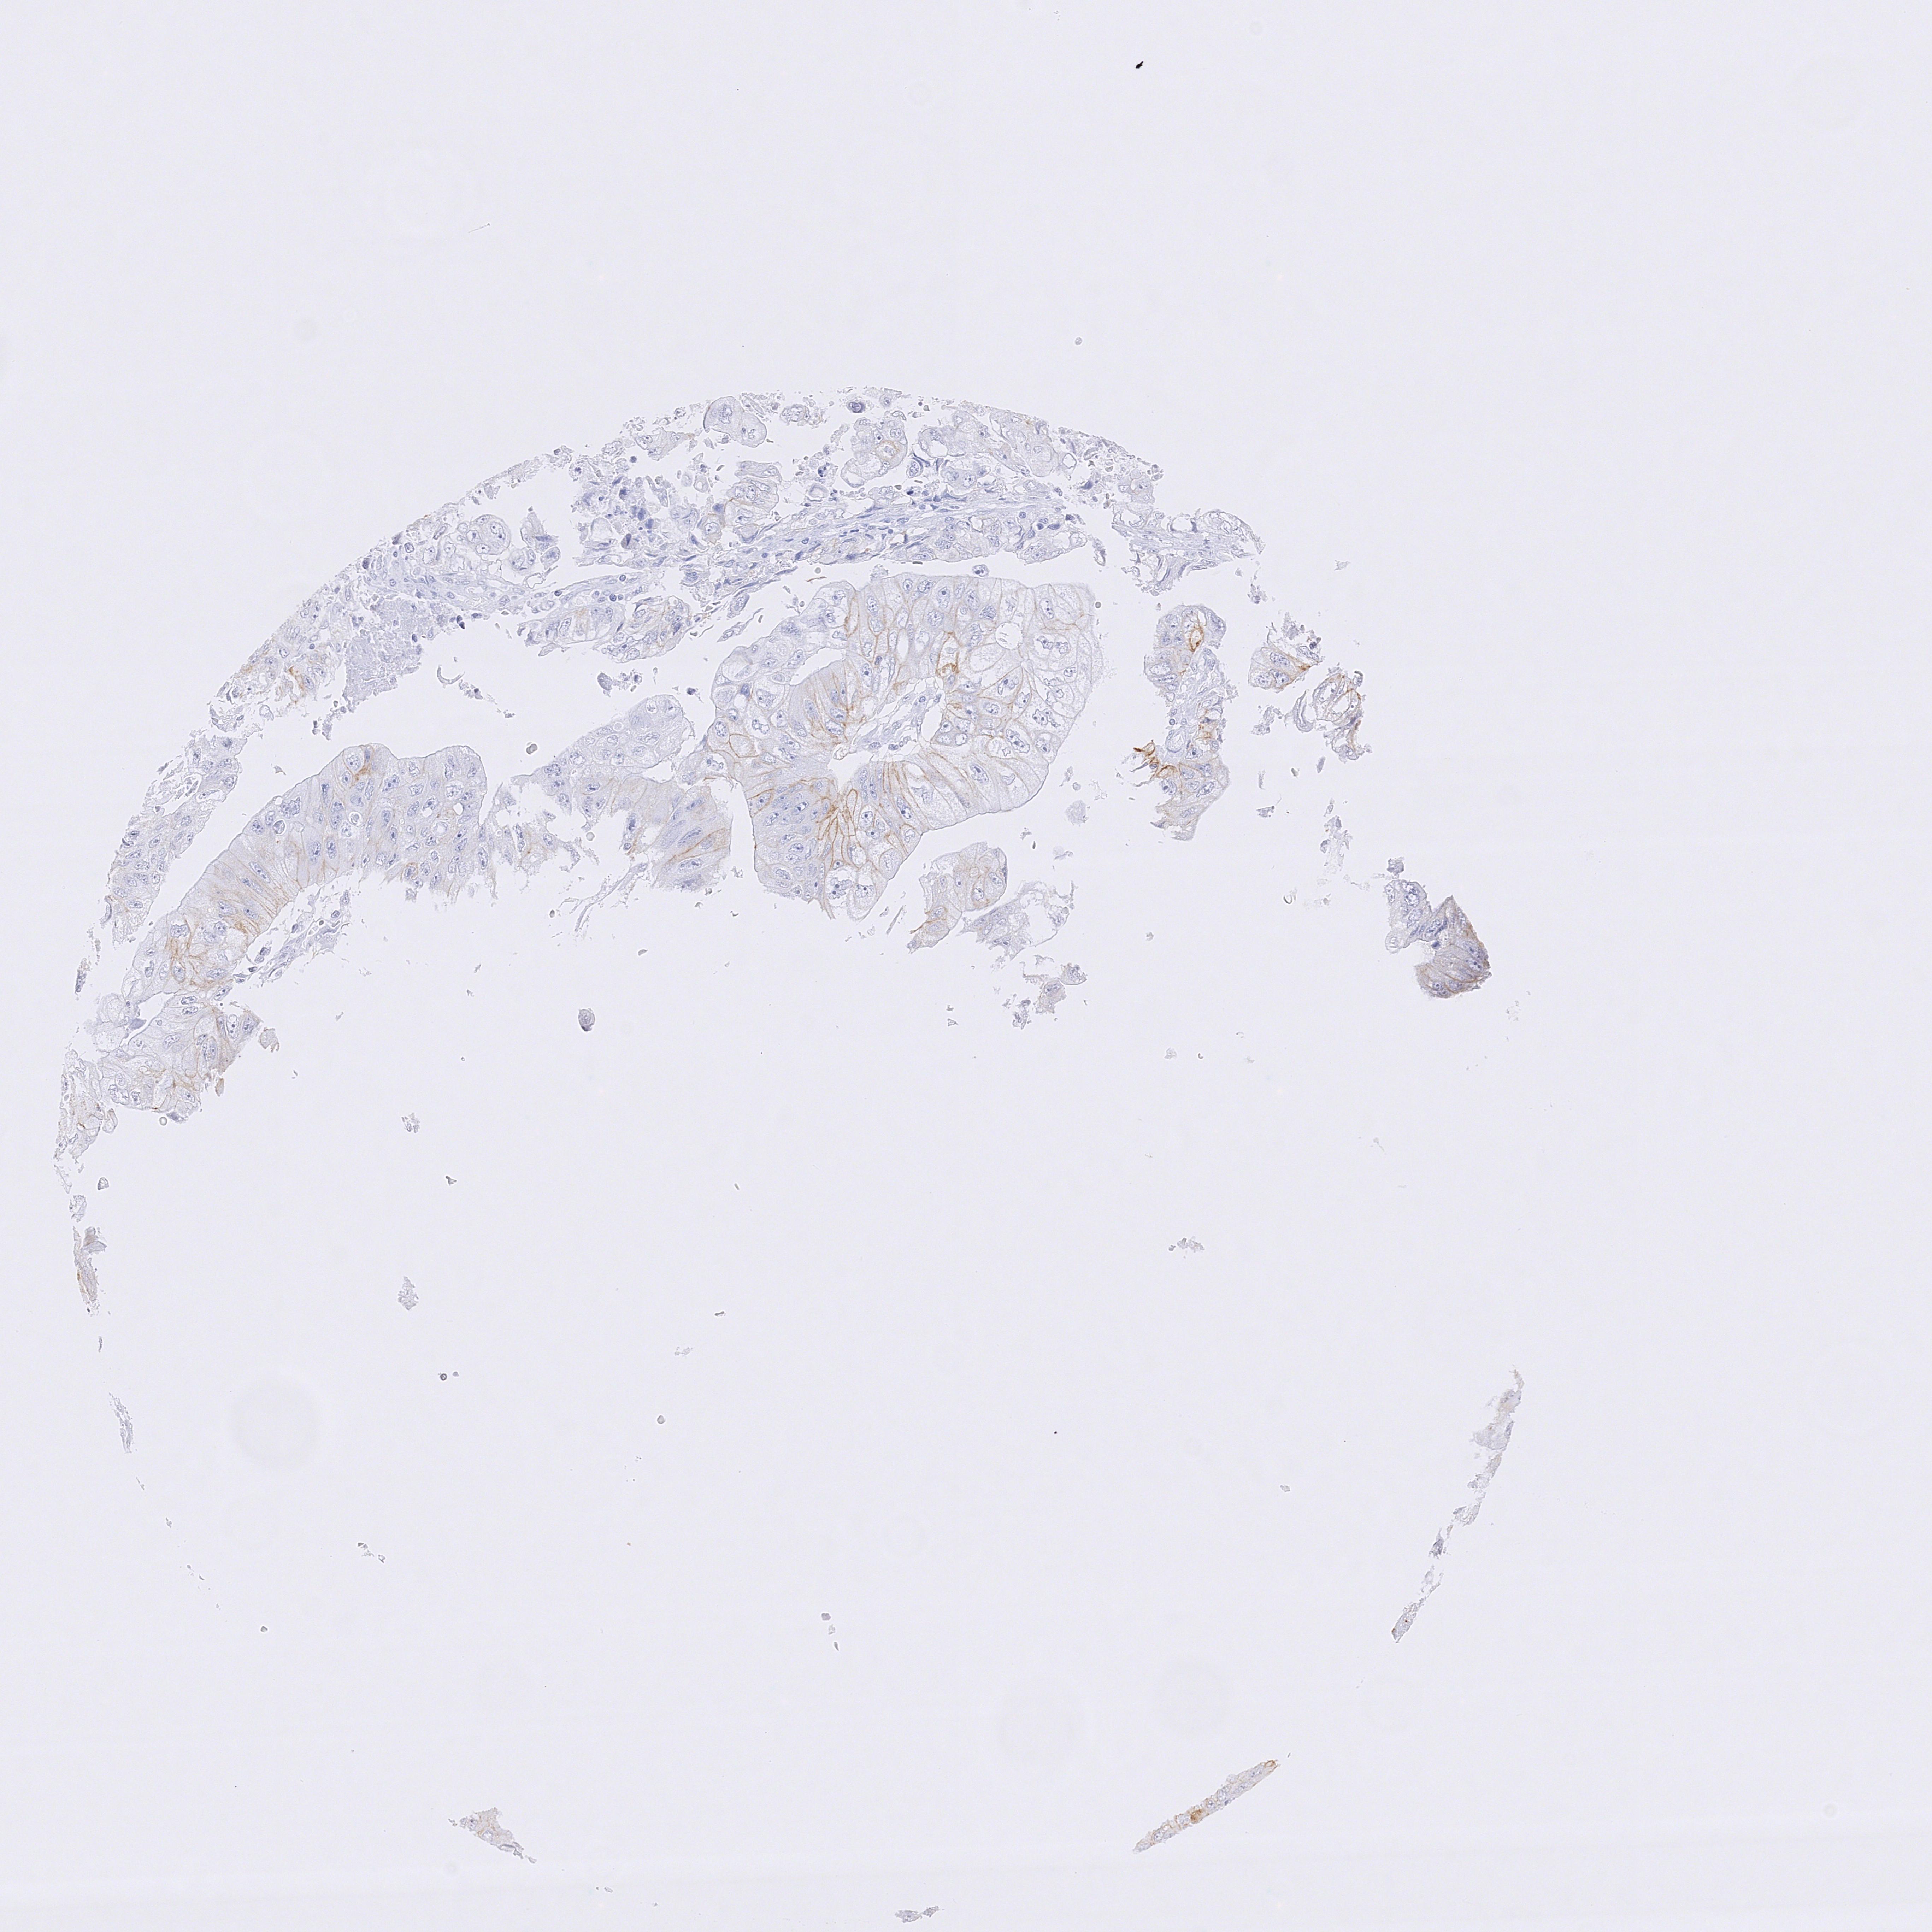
Gastroesophageal adenocarcinoma stained for HER2.
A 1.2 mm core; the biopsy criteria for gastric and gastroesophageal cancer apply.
Score 2+, which is equivocal.
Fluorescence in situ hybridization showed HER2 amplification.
IHC 2+ with this result gives a final HER2 status of positive.